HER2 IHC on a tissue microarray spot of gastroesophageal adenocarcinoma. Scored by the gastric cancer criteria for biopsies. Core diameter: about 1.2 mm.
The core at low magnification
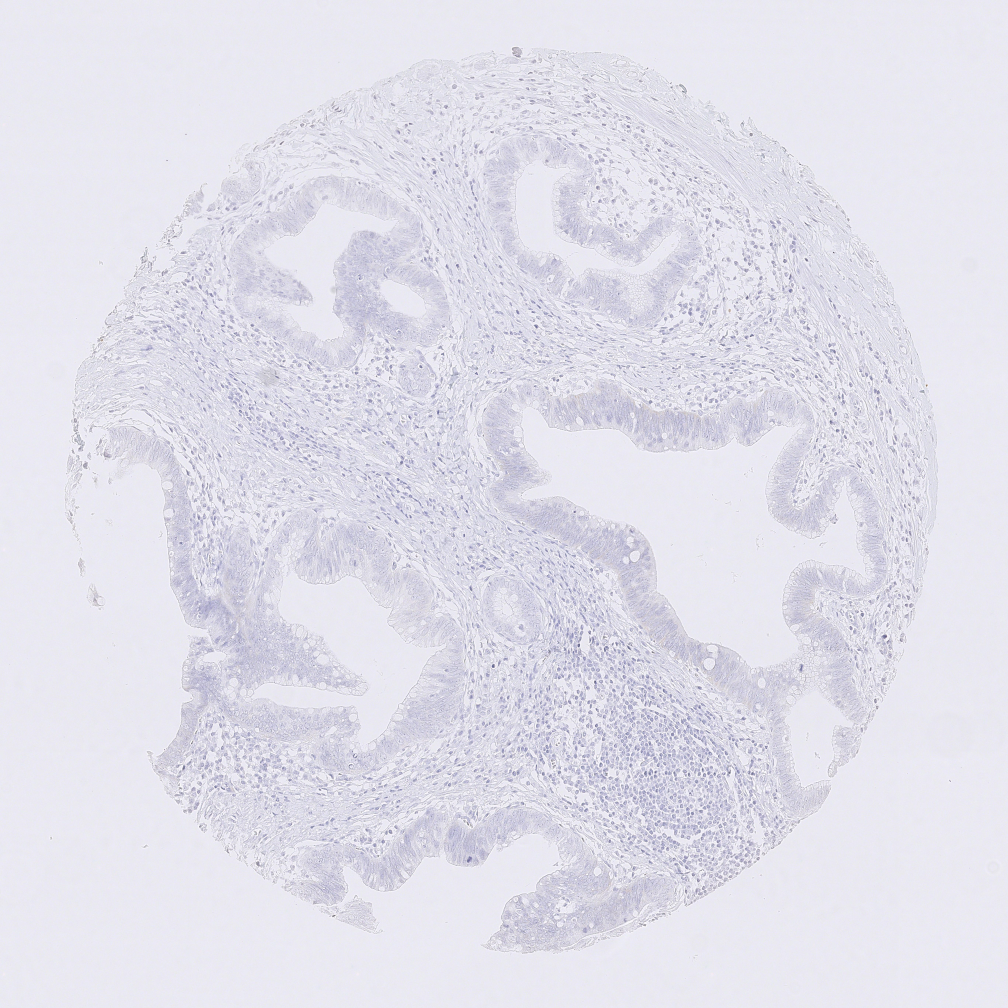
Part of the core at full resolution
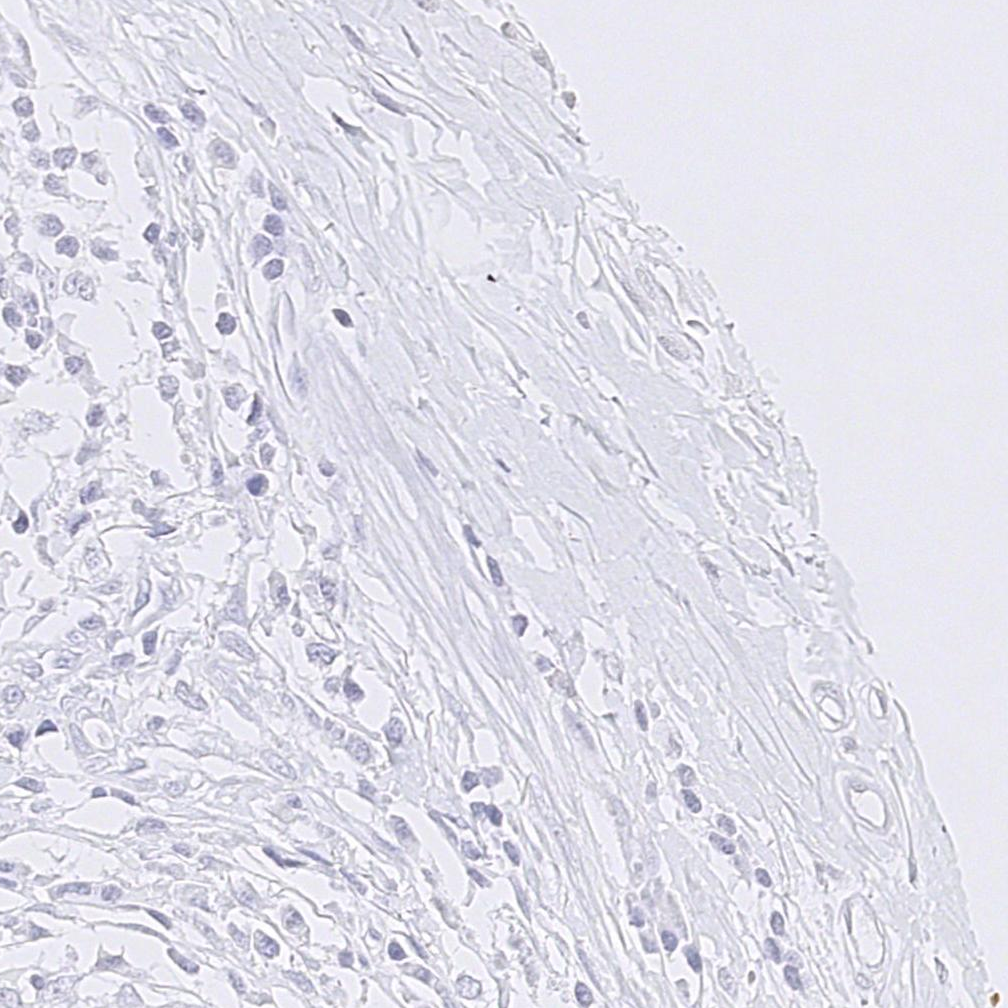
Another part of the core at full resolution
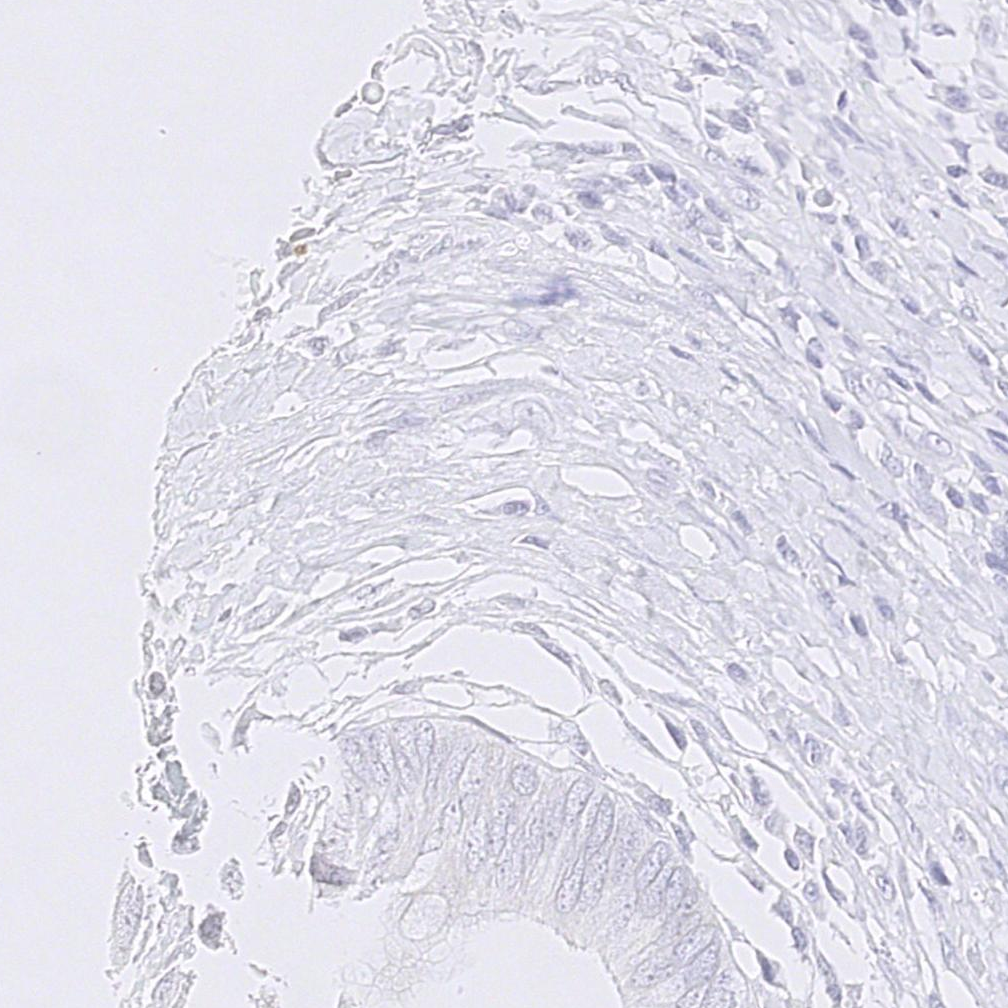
{"her2_score": "0", "interpretation": "negative"}